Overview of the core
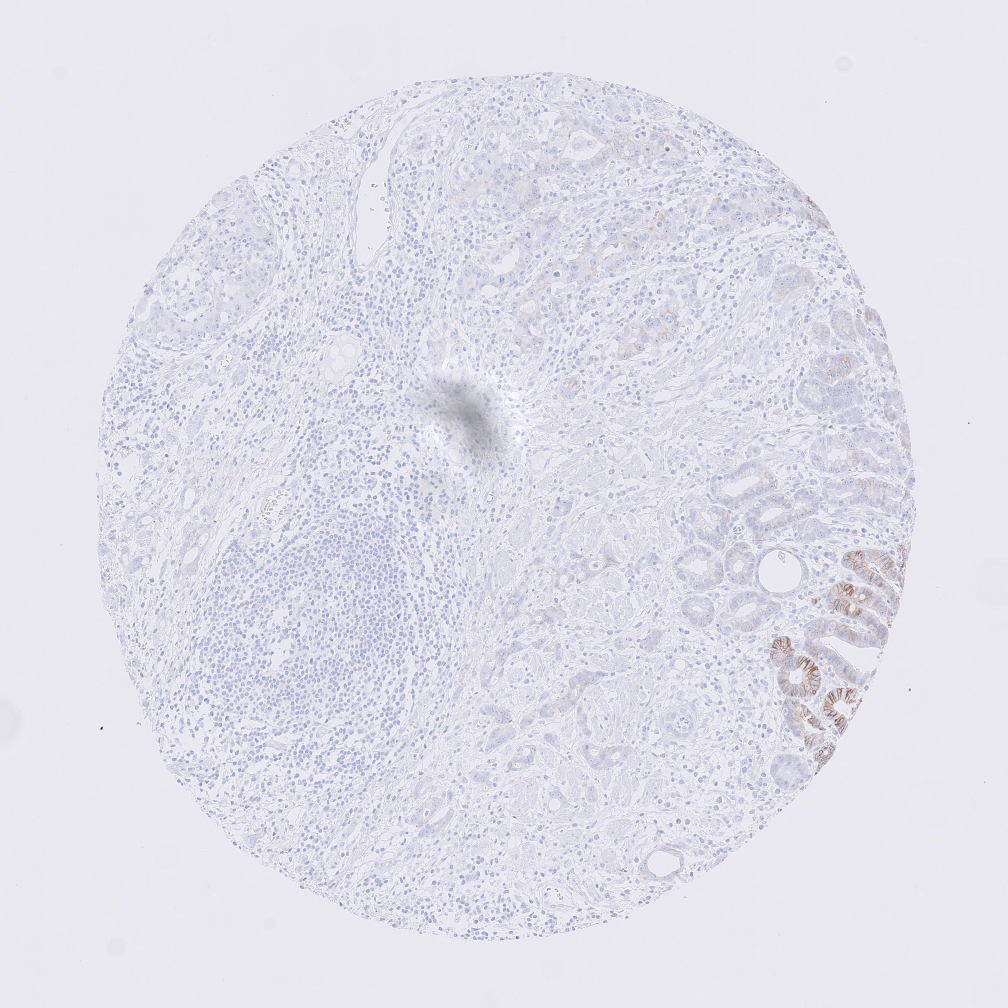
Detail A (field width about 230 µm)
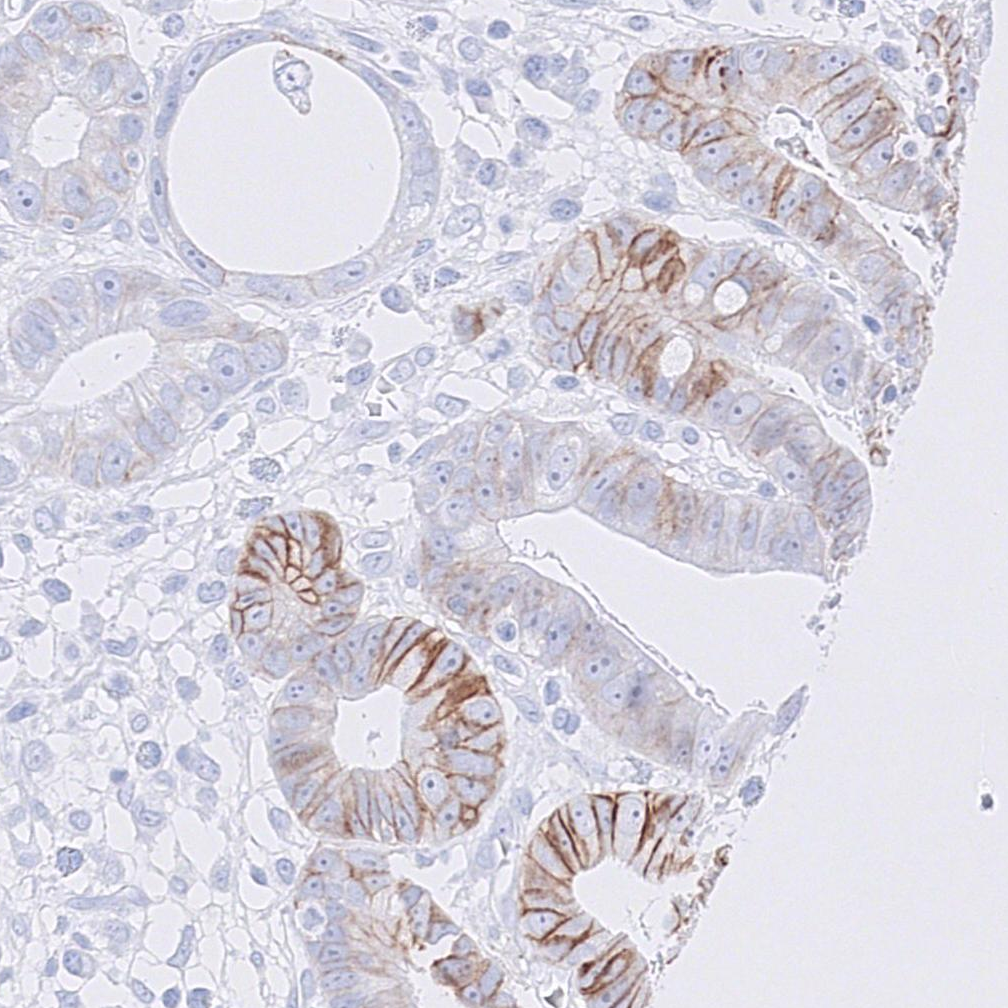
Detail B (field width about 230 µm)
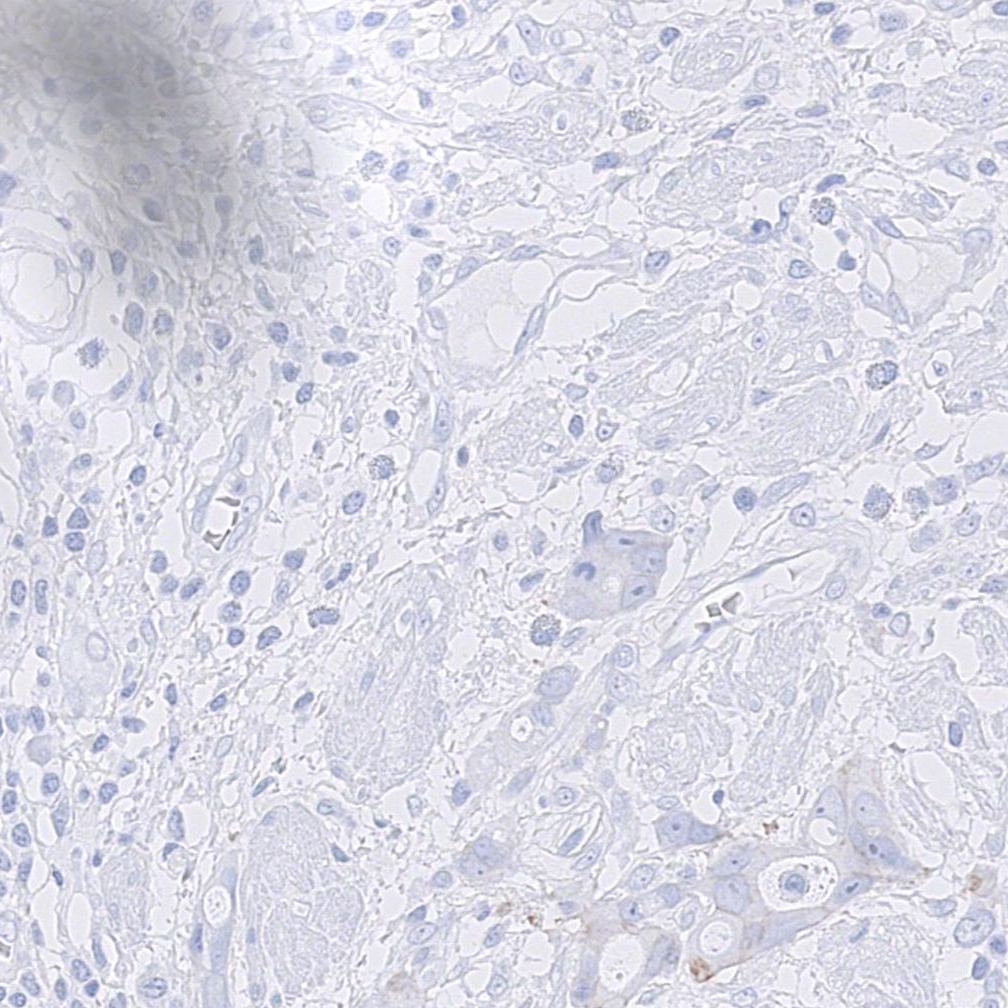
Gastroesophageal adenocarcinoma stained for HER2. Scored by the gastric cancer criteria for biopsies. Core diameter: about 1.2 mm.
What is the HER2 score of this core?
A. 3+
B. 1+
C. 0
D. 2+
D. 2+
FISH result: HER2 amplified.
Final HER2 status: positive.